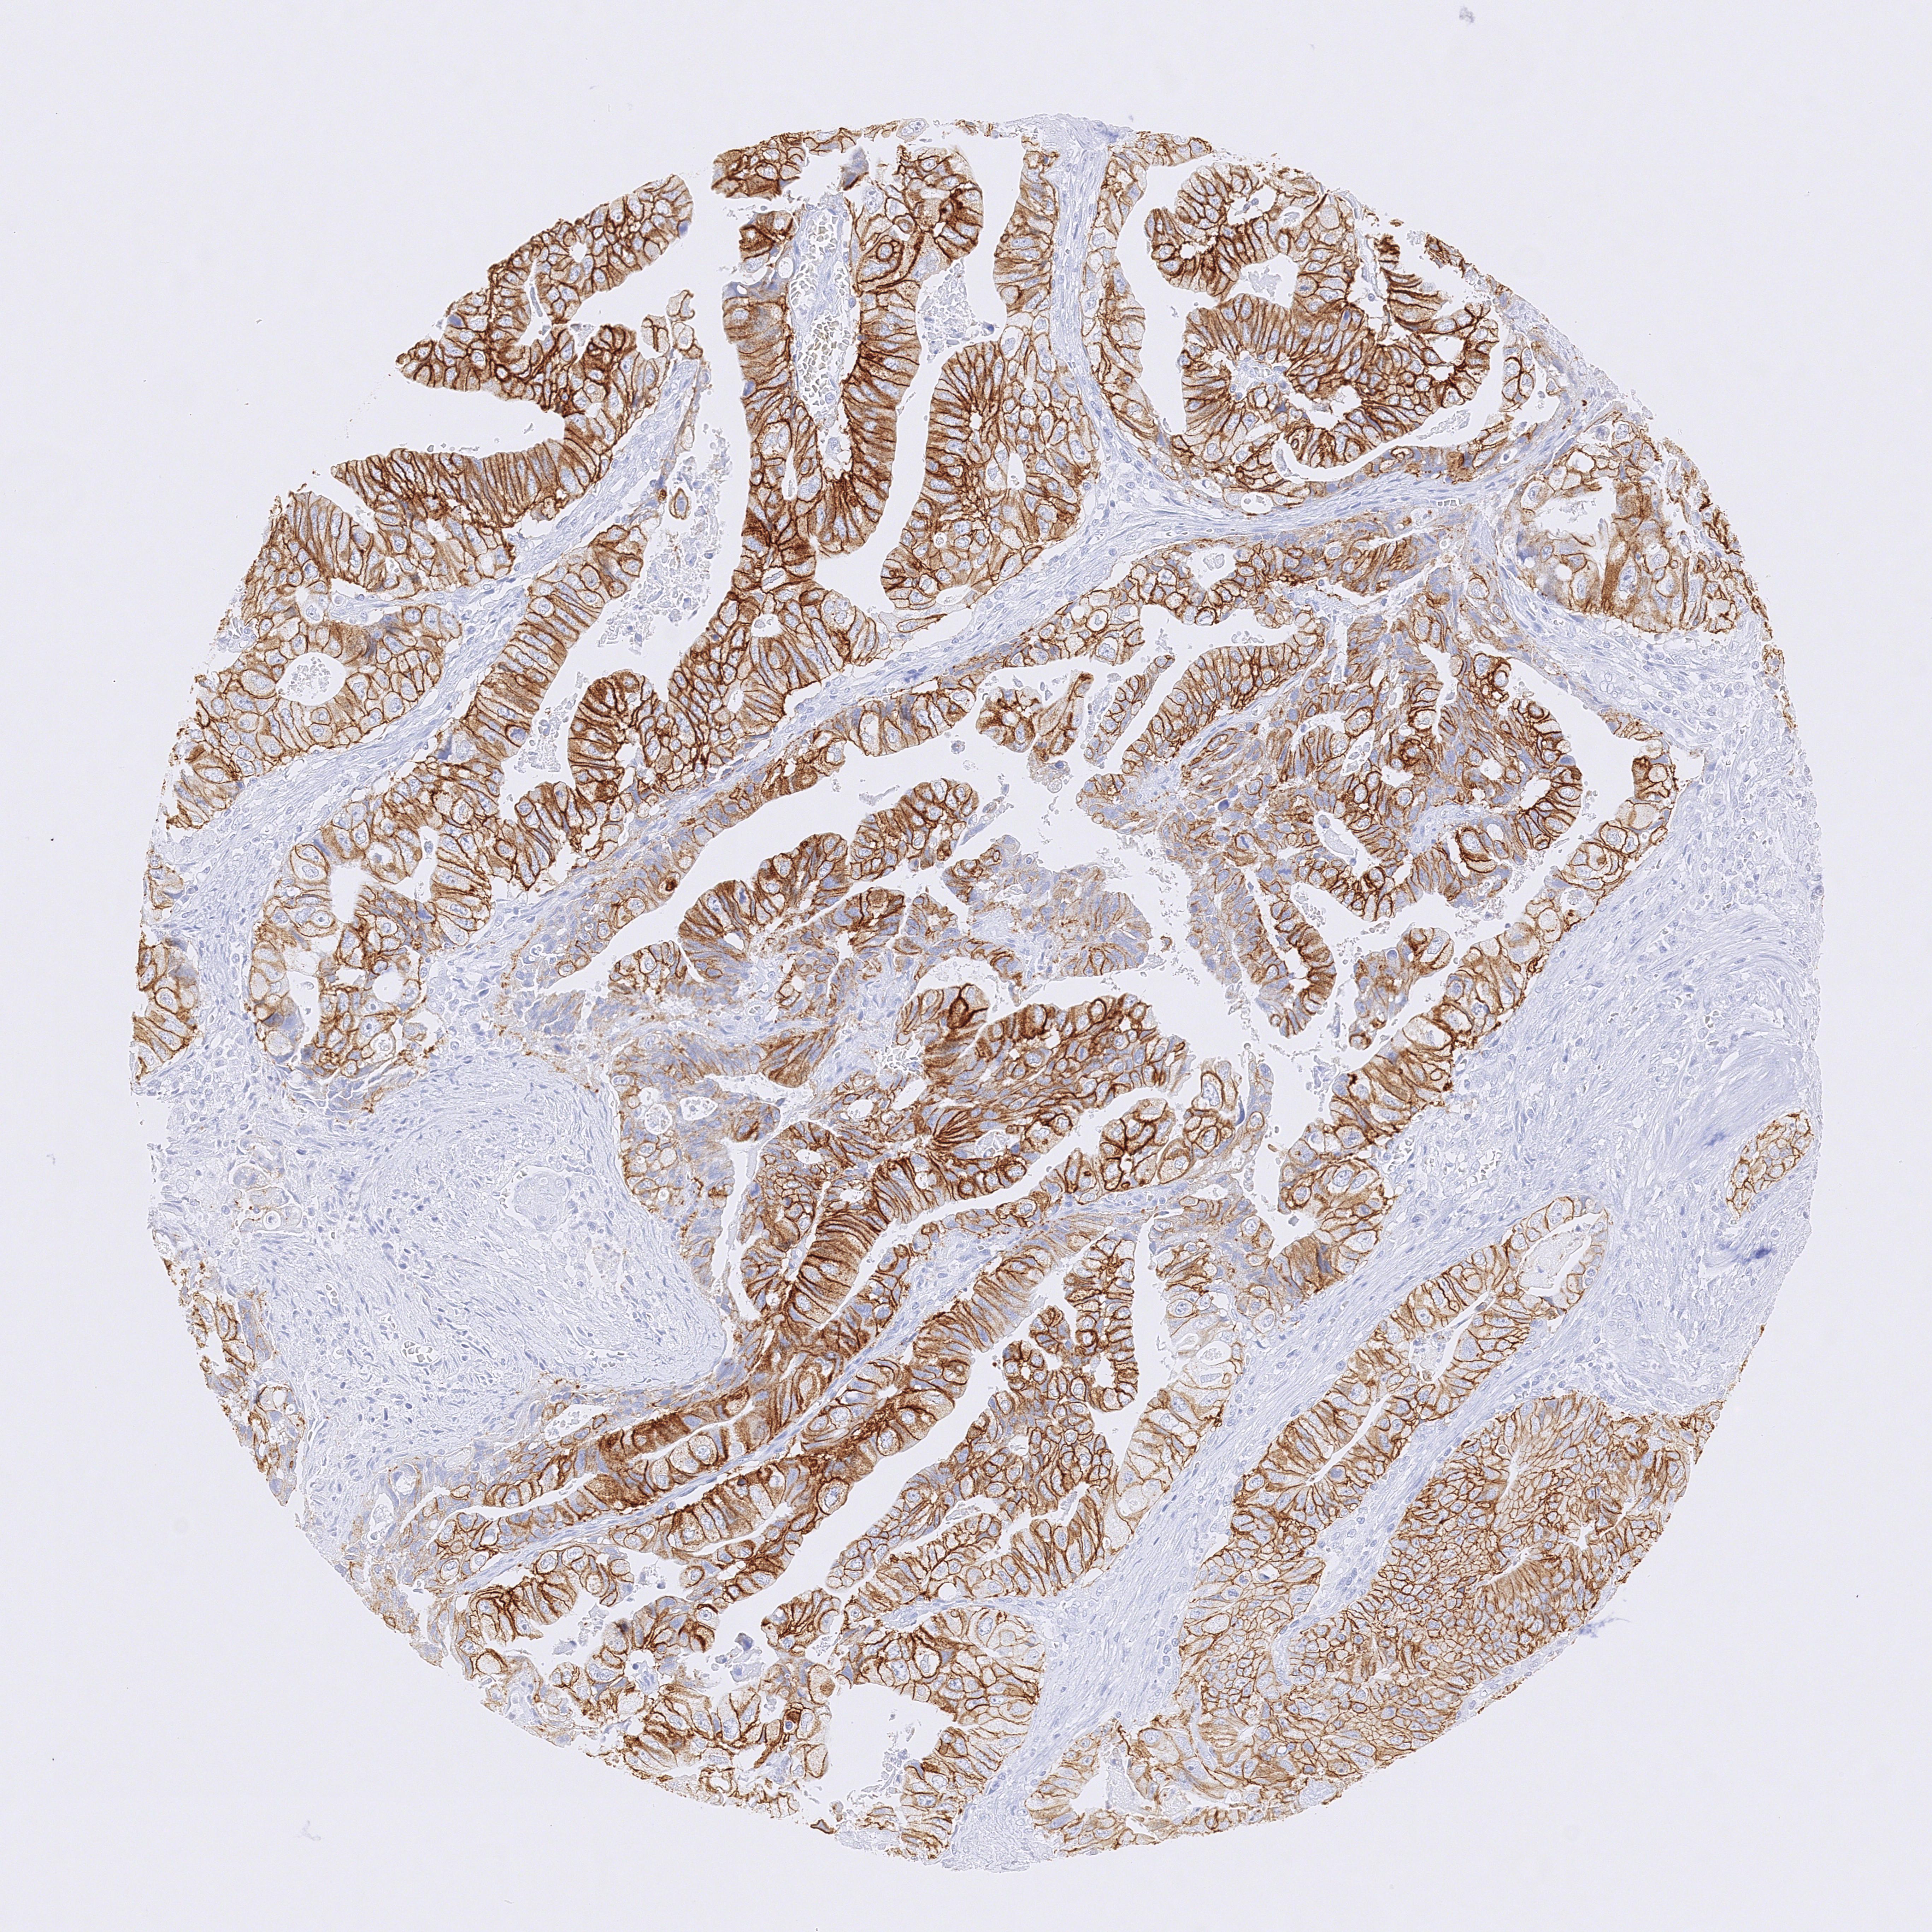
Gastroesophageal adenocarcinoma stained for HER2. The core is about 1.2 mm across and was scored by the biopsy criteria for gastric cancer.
IHC score 3+, defined as strong complete, basolateral or lateral membrane staining in a group of at least 5 tumor cells. The result is positive.